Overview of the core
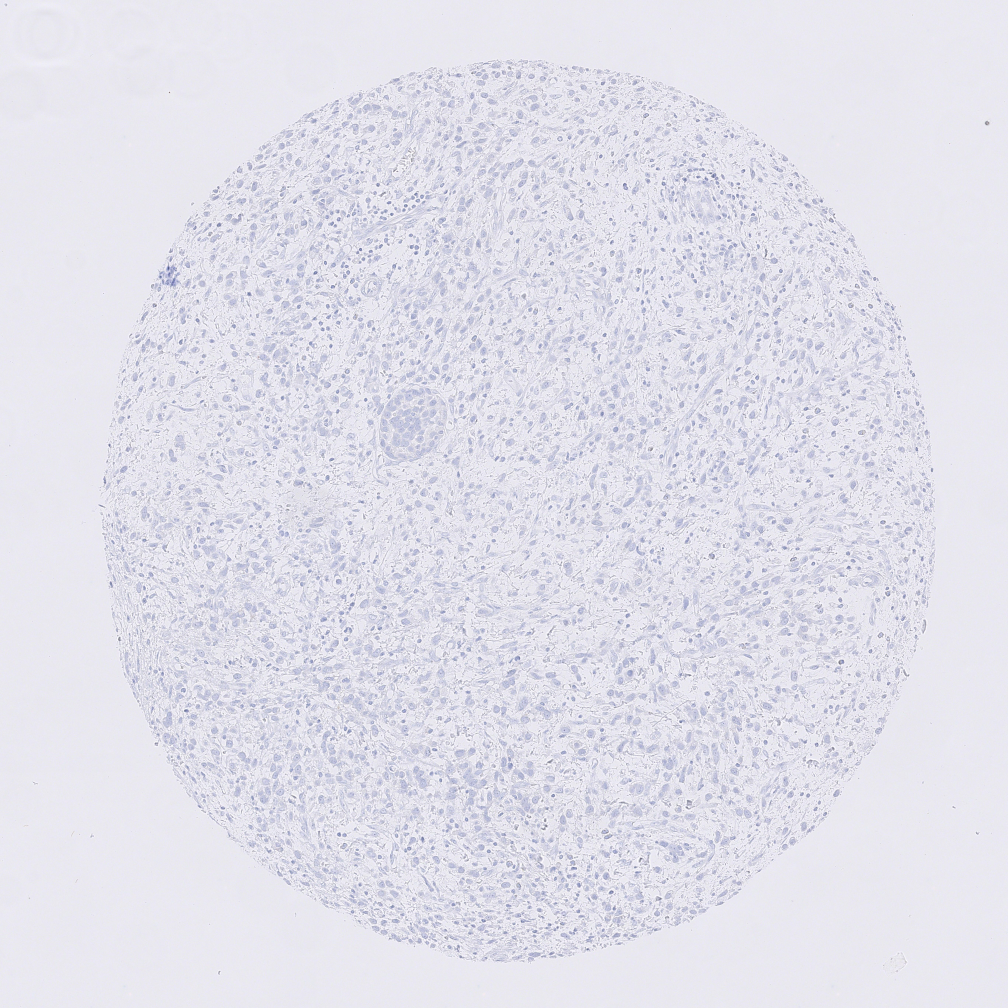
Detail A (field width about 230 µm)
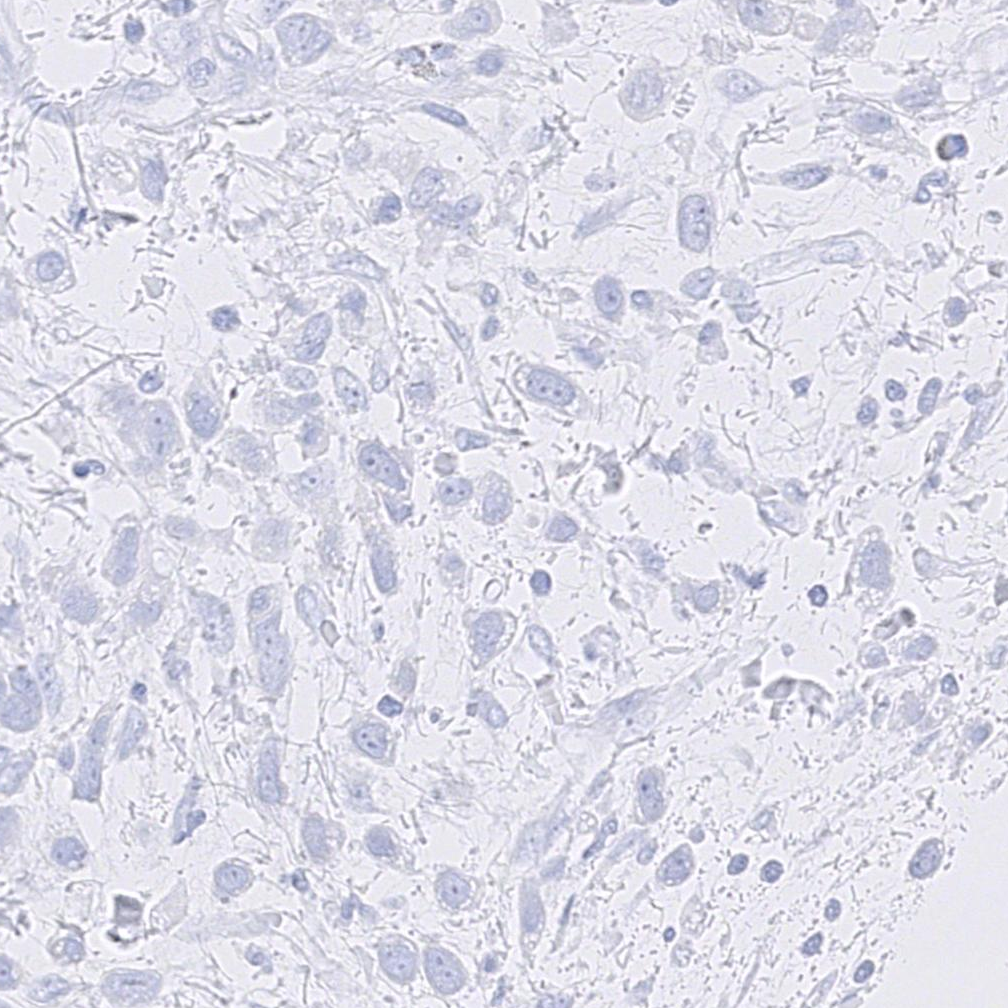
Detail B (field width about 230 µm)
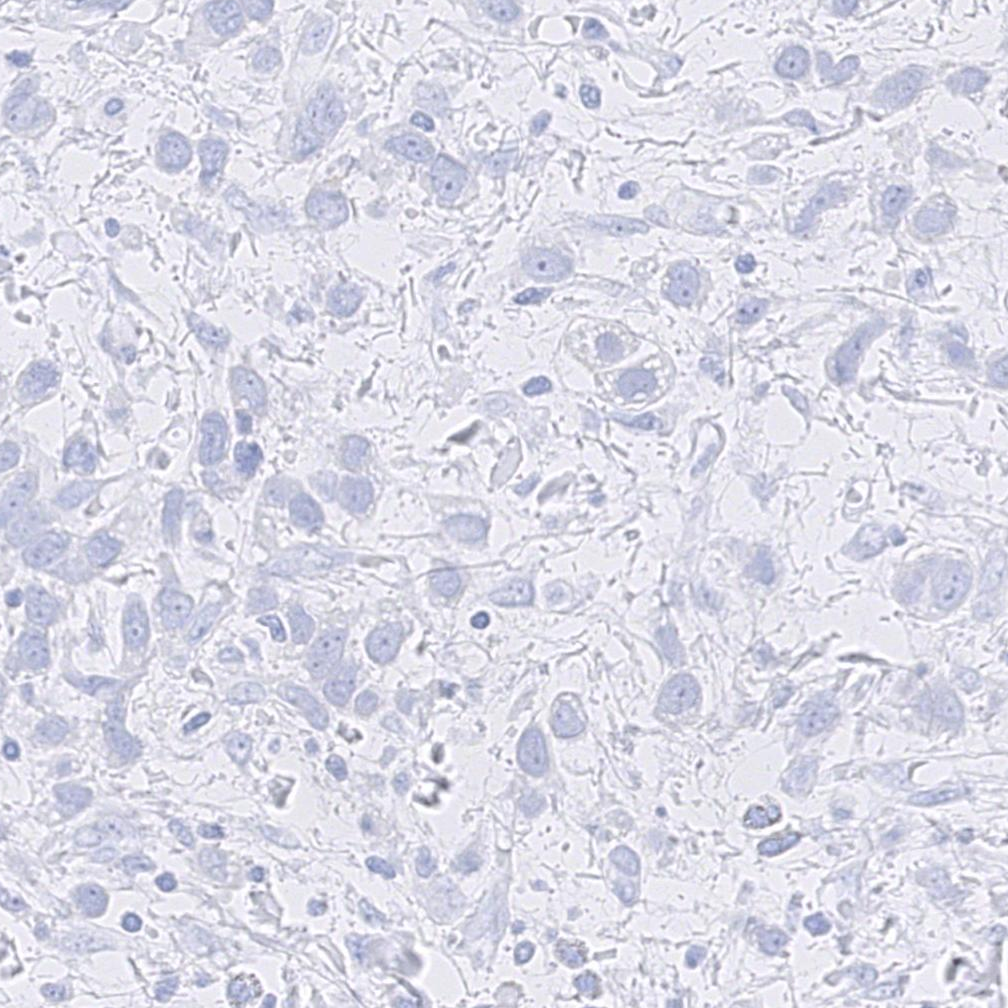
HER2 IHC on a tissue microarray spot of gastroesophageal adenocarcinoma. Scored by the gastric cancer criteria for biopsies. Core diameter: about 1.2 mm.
HER2 score 0, defined as no group of 5 or more tumor cells with membrane staining. The result is negative.